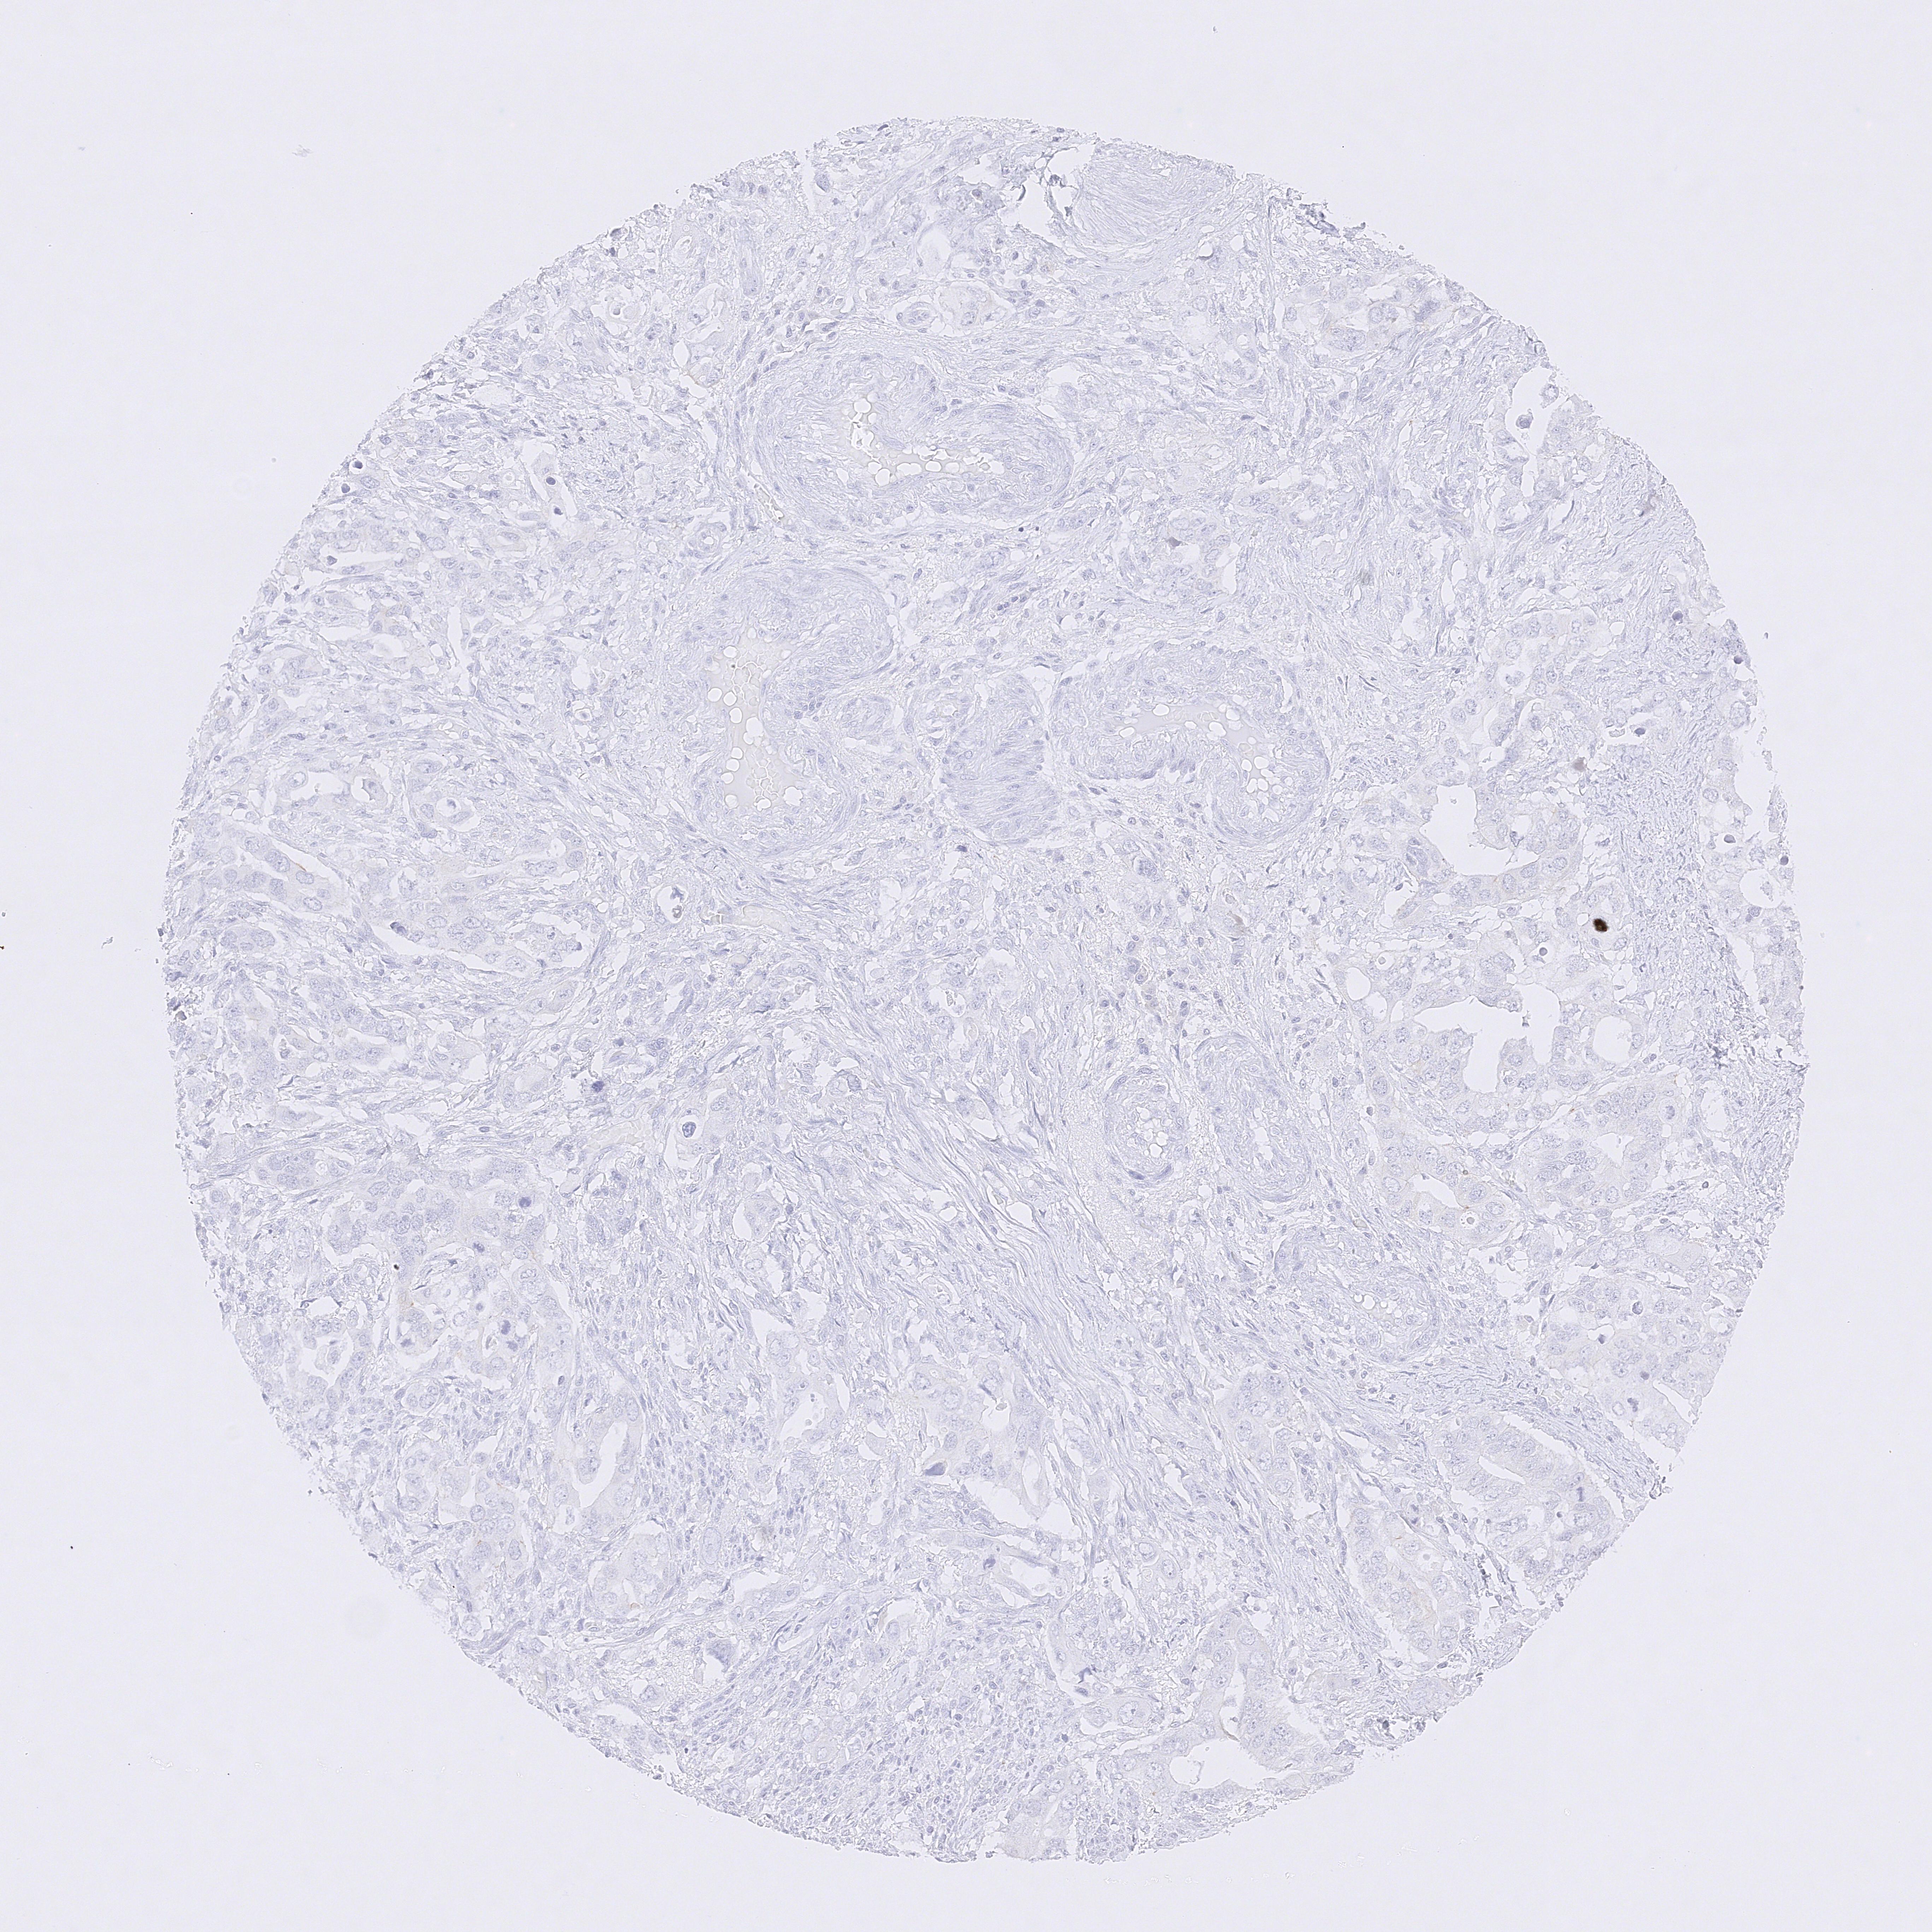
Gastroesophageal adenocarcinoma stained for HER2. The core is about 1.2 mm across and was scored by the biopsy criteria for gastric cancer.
IHC score: 0
Interpretation: negative